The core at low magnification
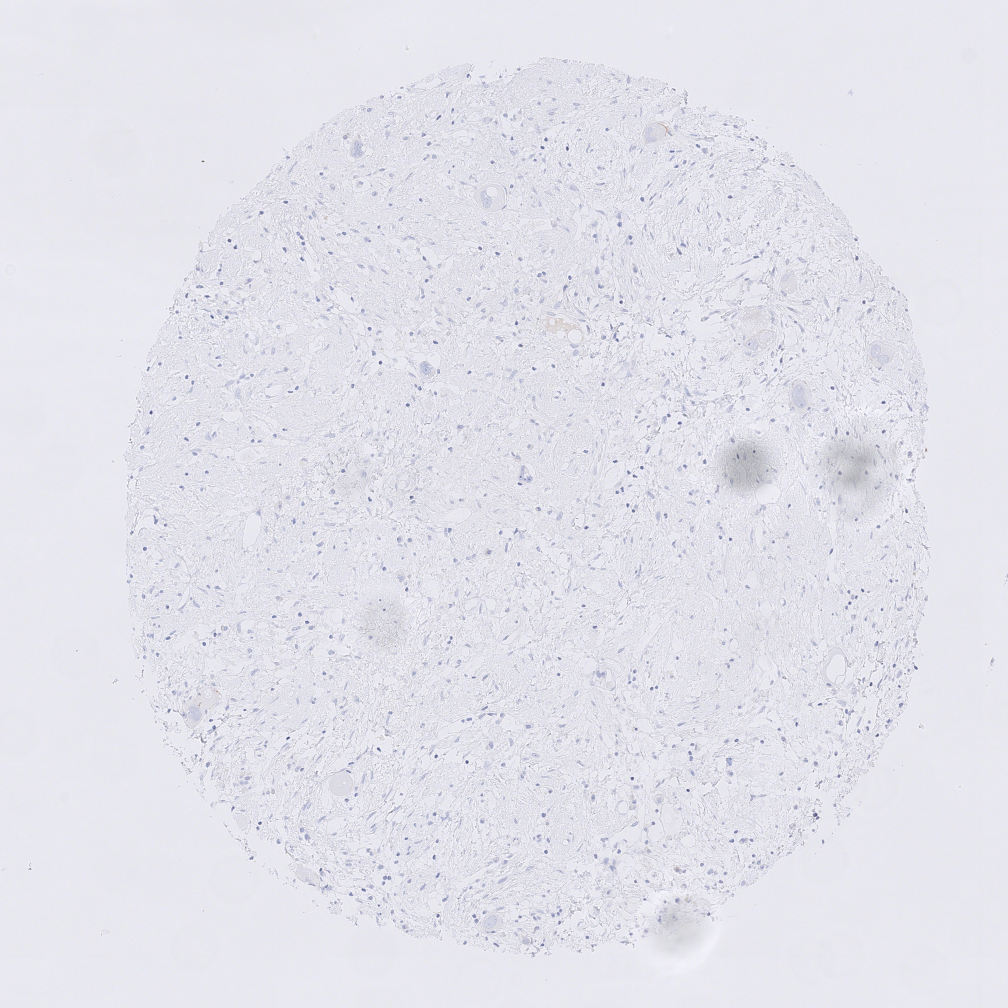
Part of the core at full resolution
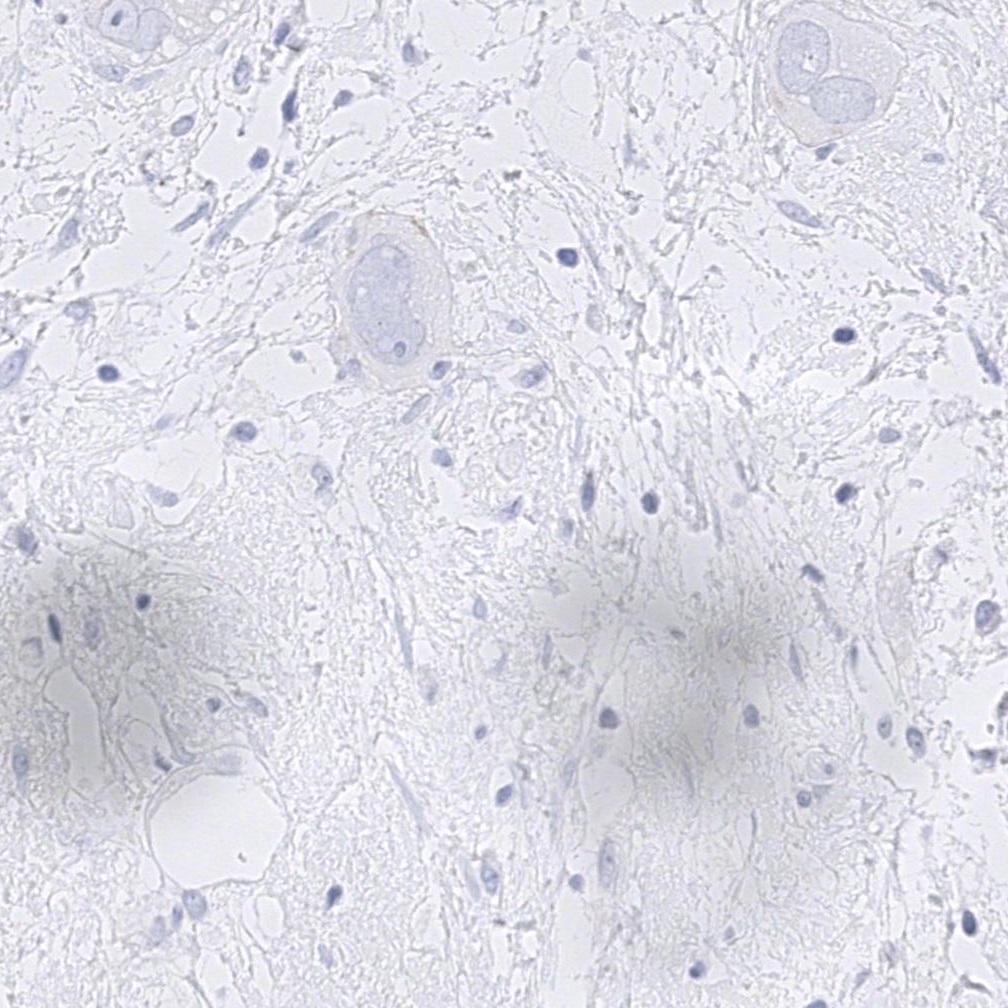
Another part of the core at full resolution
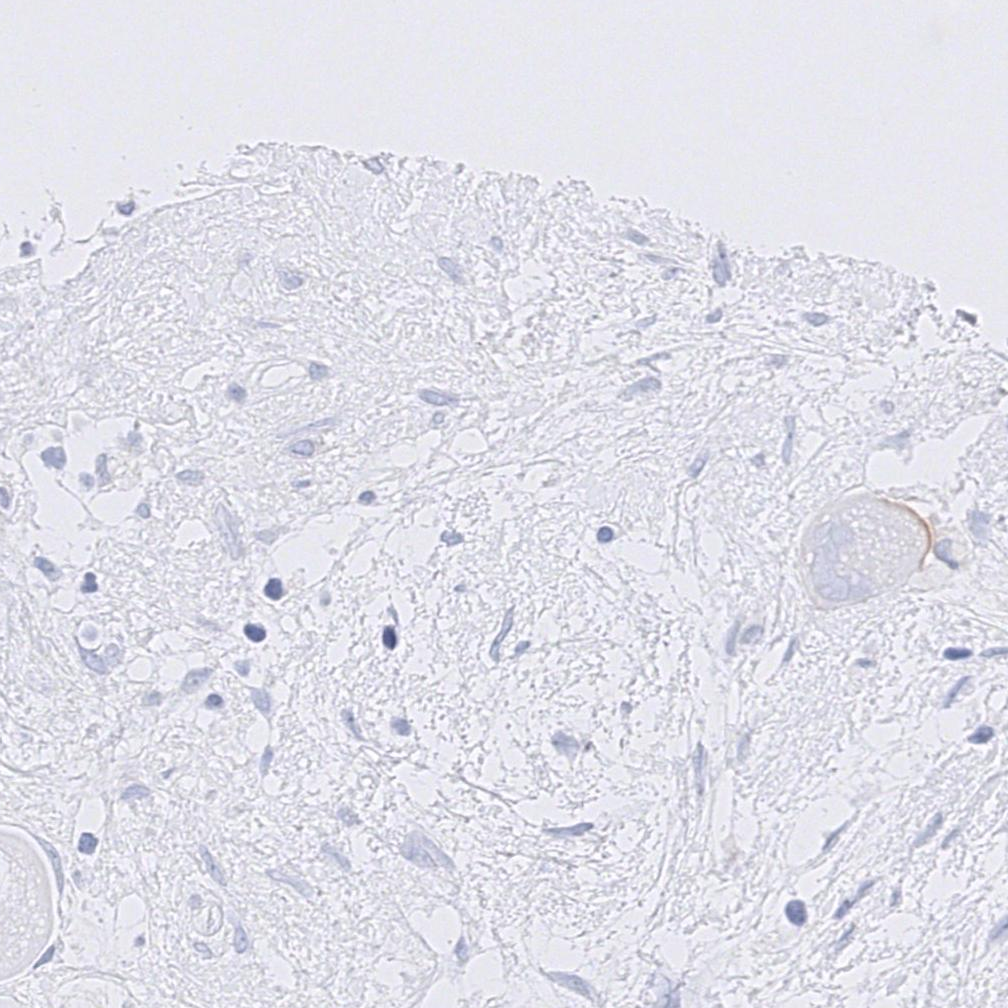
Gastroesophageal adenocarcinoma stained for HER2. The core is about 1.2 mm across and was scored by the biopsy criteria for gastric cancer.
{"her2_status": "negative"}